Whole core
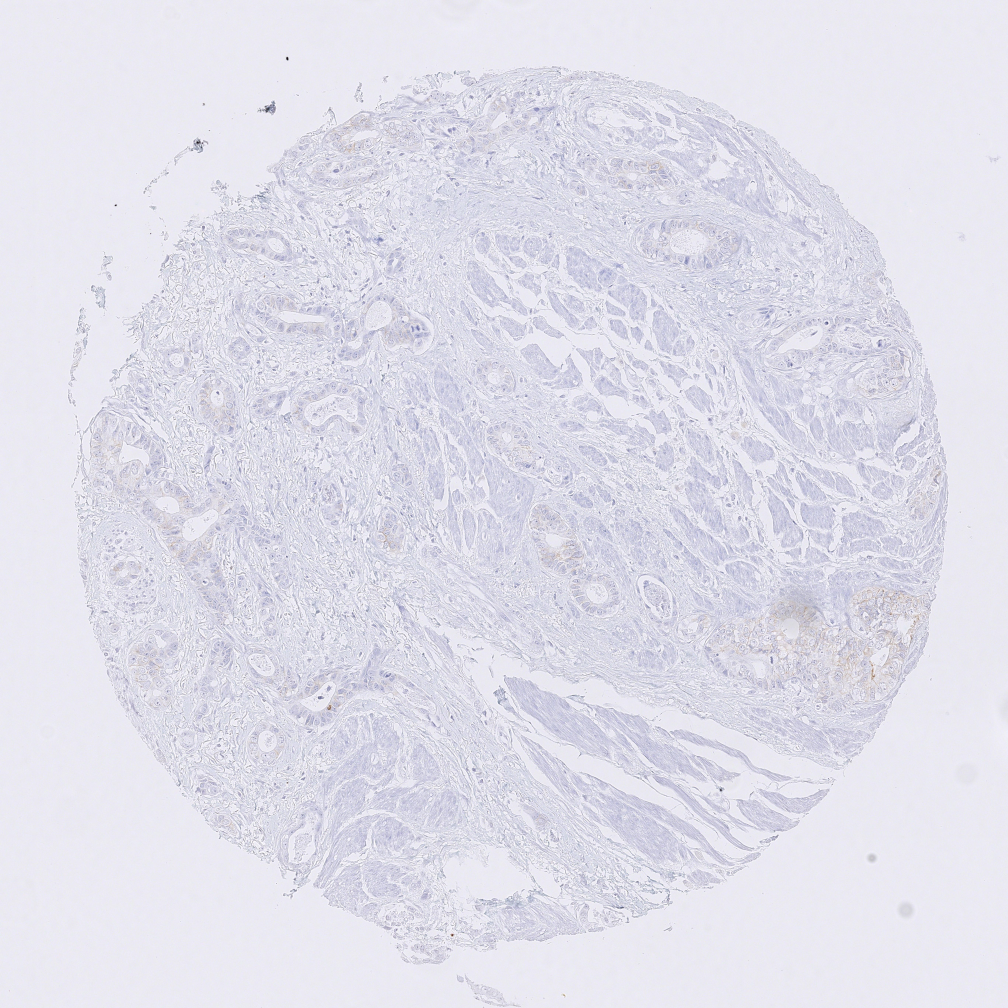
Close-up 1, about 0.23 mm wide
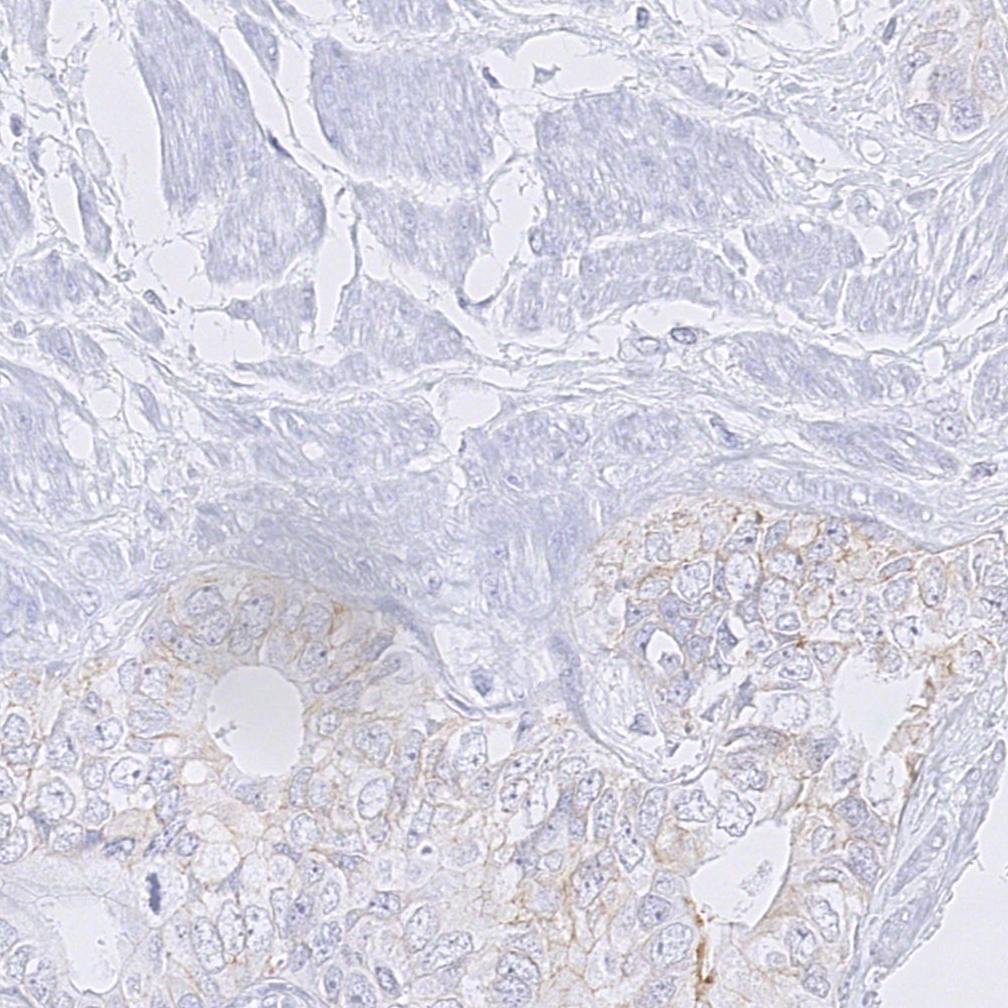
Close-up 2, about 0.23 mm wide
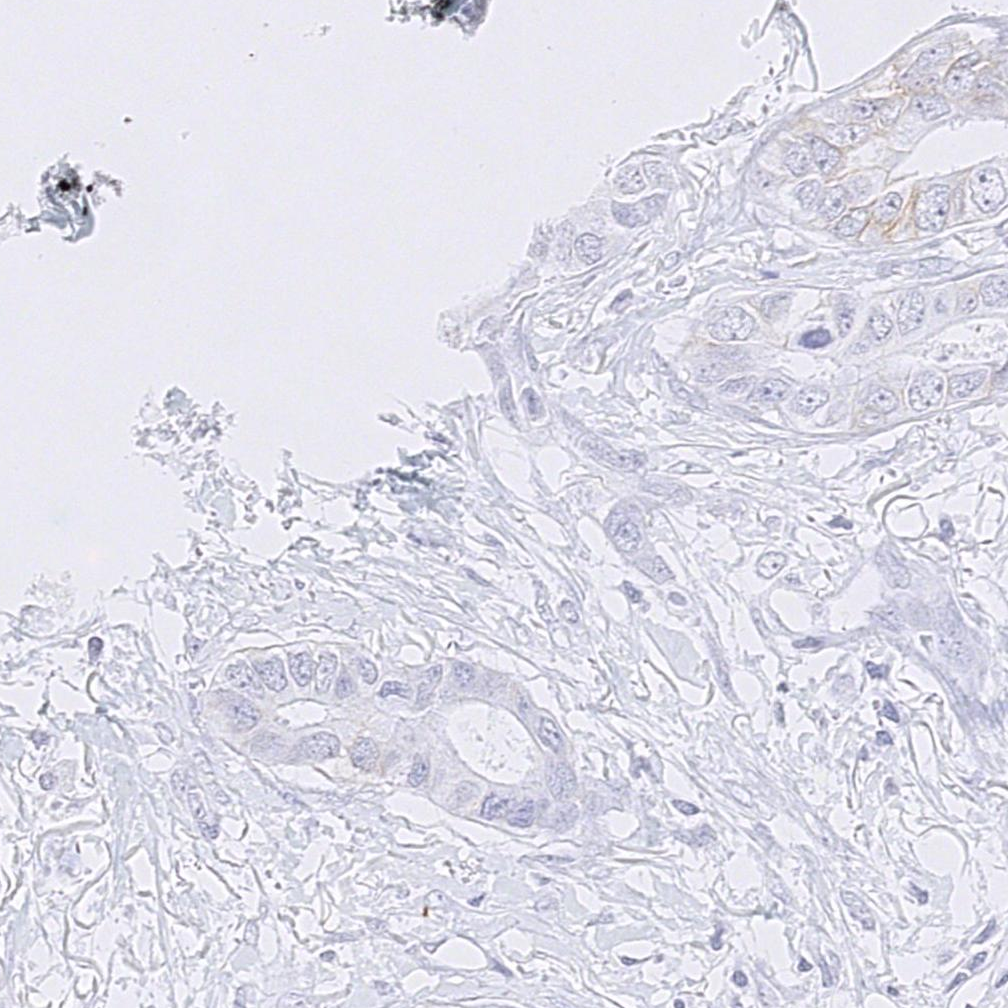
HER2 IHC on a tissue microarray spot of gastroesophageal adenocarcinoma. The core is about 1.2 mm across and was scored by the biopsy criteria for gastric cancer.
IHC score: 0 (negative).